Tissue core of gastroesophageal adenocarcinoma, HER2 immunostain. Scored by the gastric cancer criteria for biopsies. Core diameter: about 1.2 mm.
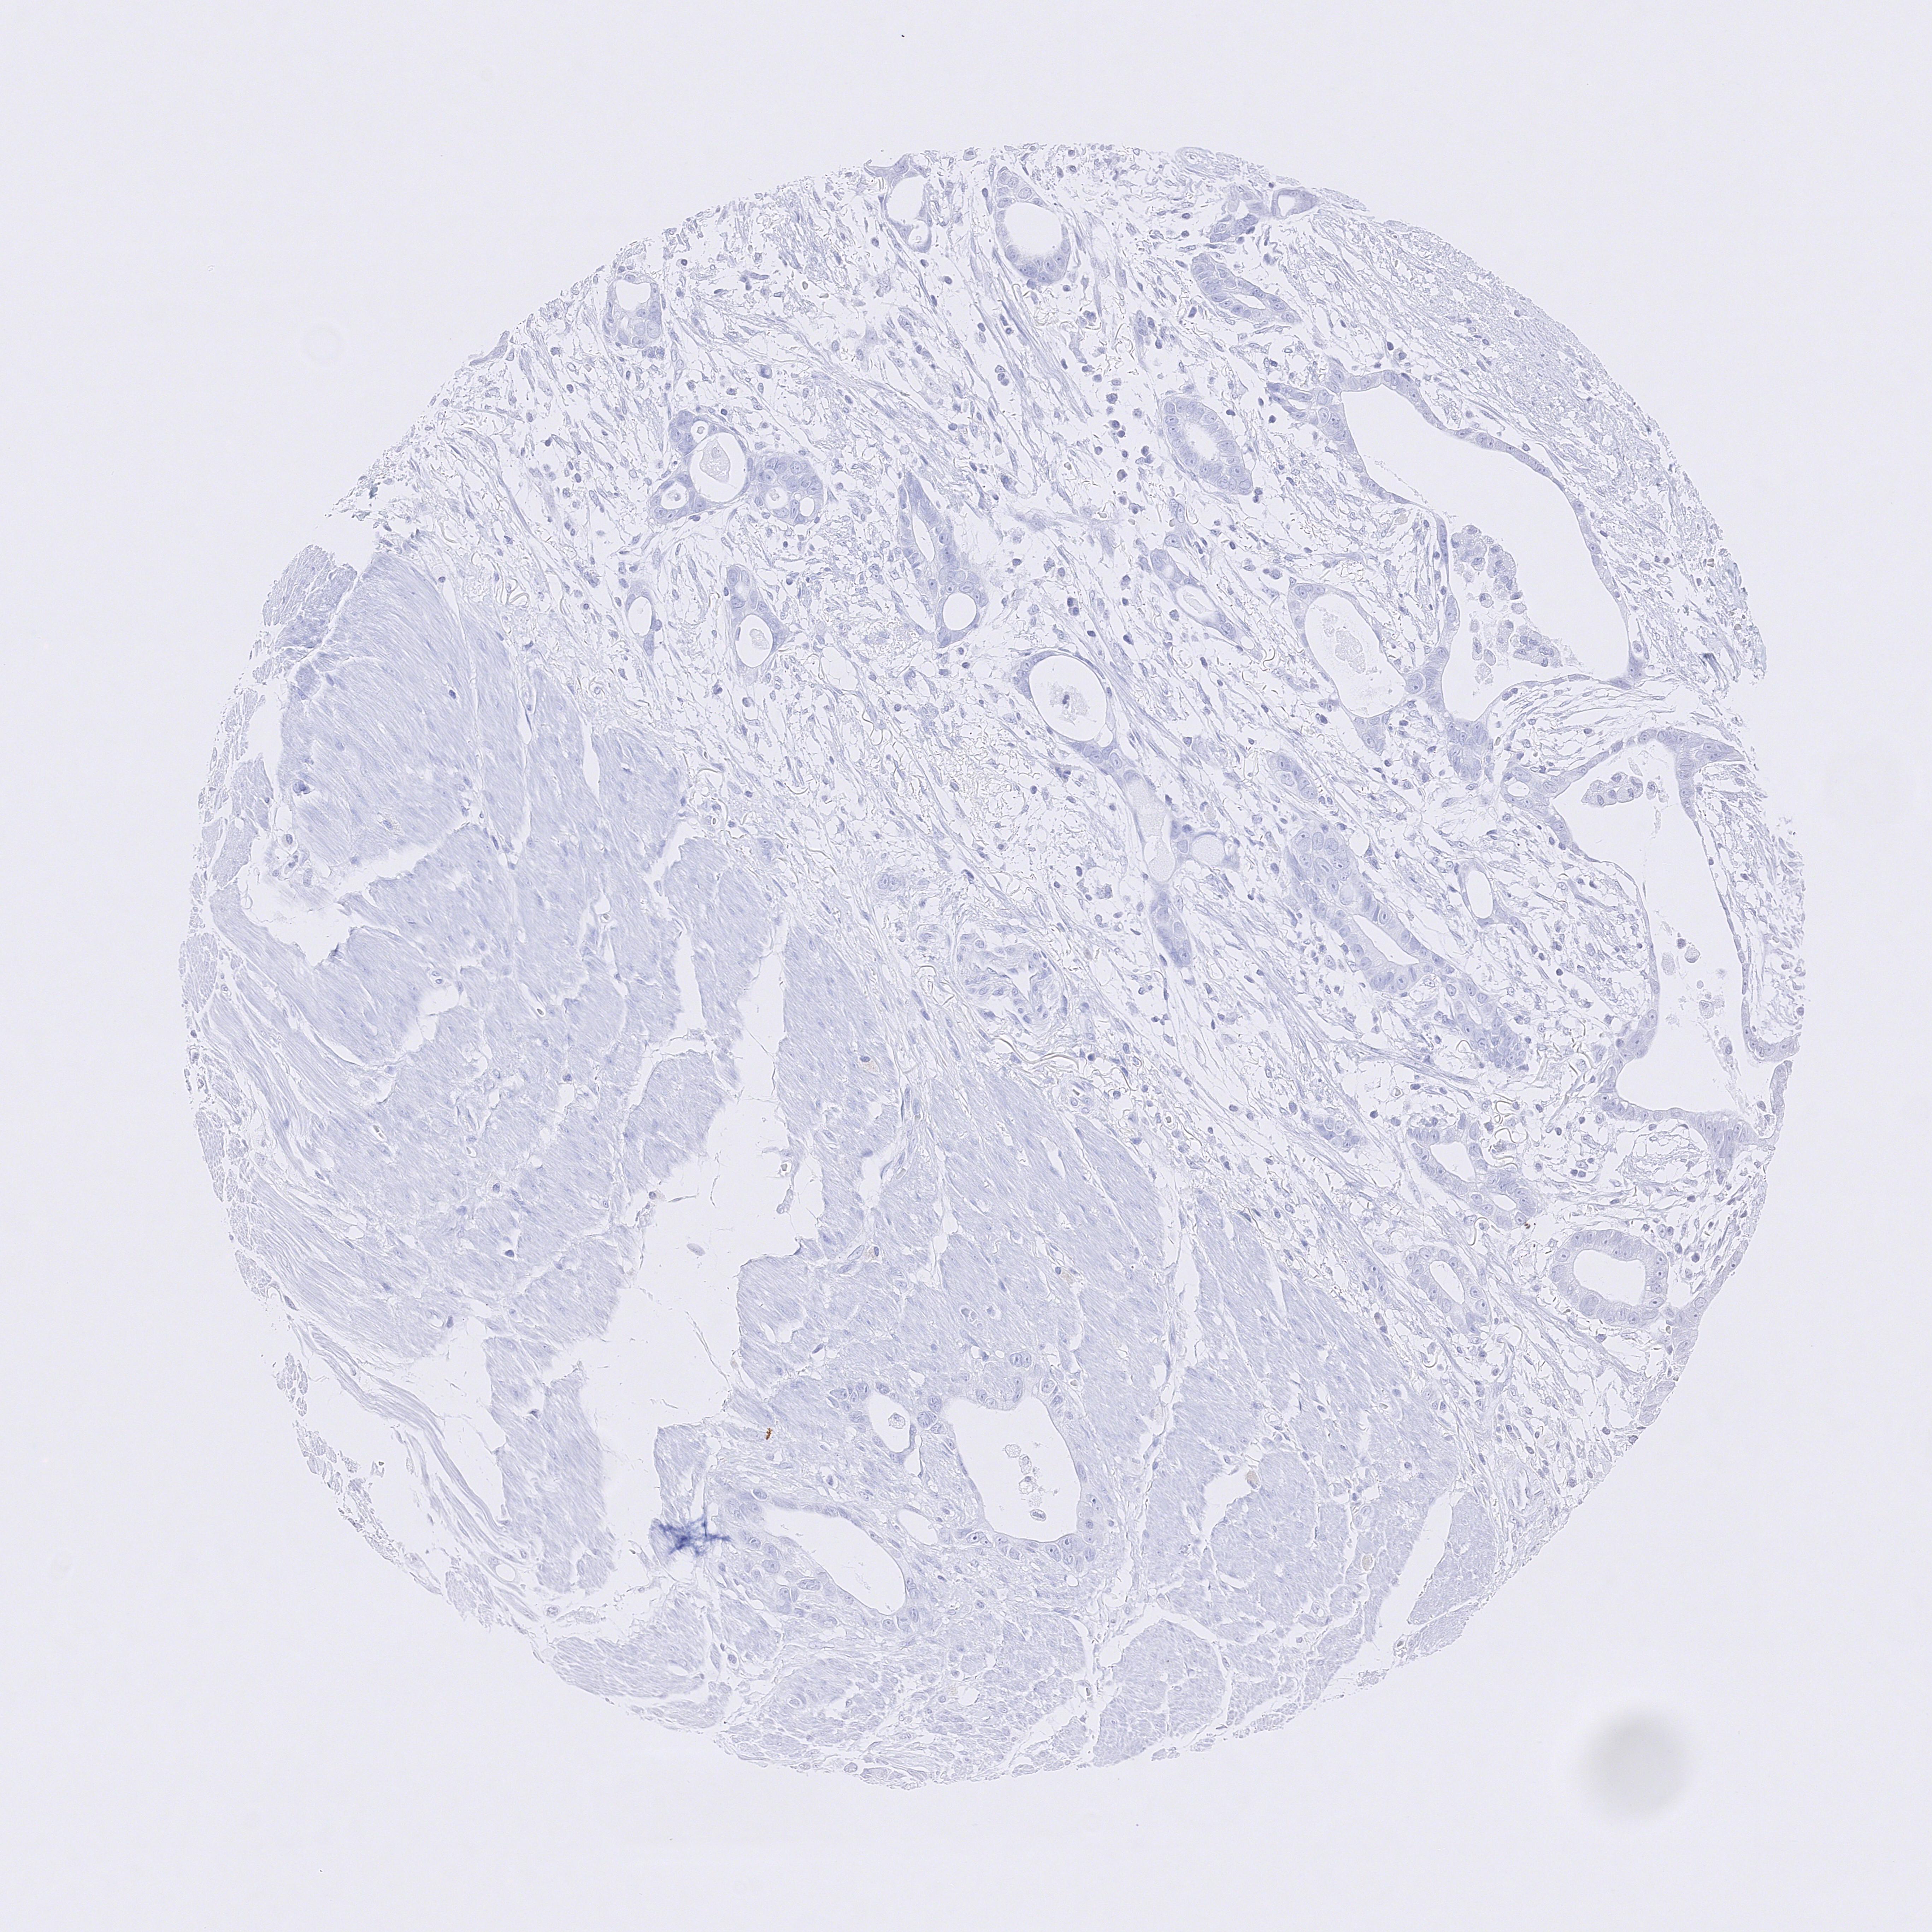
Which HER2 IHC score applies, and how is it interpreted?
HER2 IHC score 0, defined as no group of 5 or more tumor cells with membrane staining. The result is negative.